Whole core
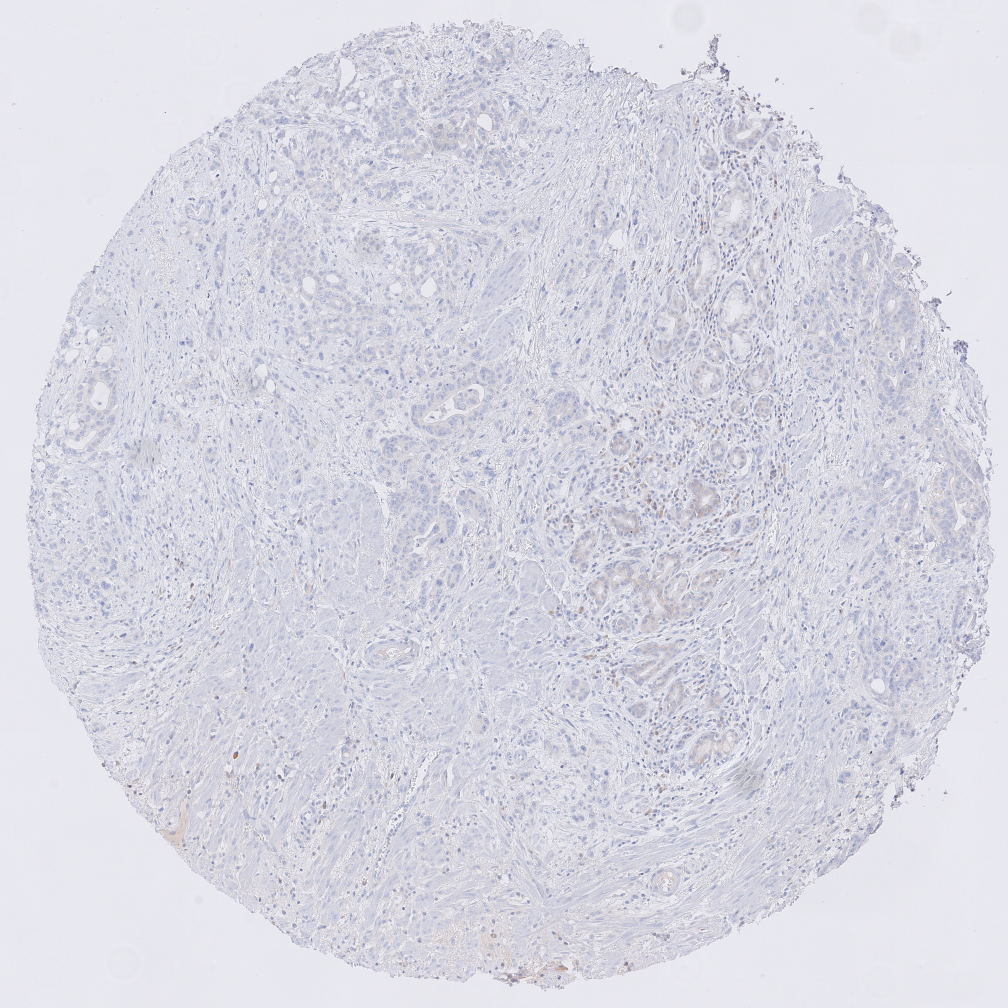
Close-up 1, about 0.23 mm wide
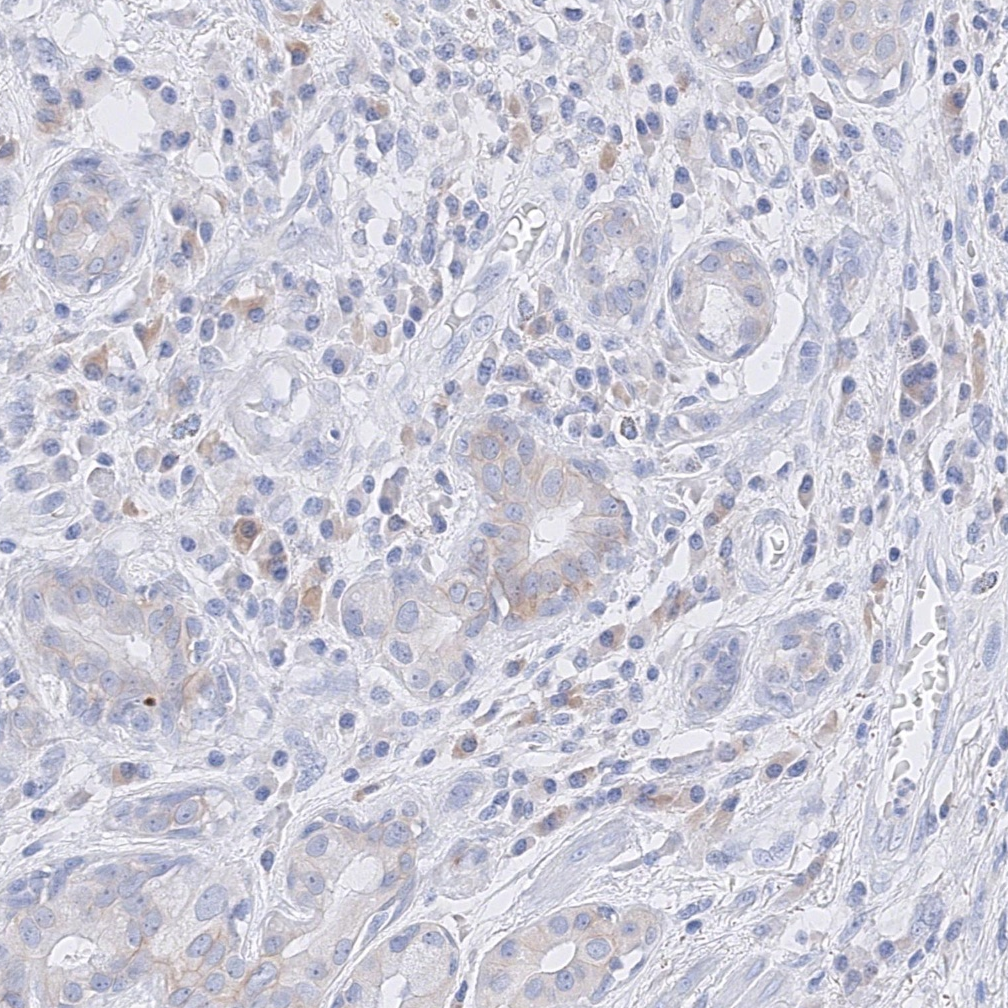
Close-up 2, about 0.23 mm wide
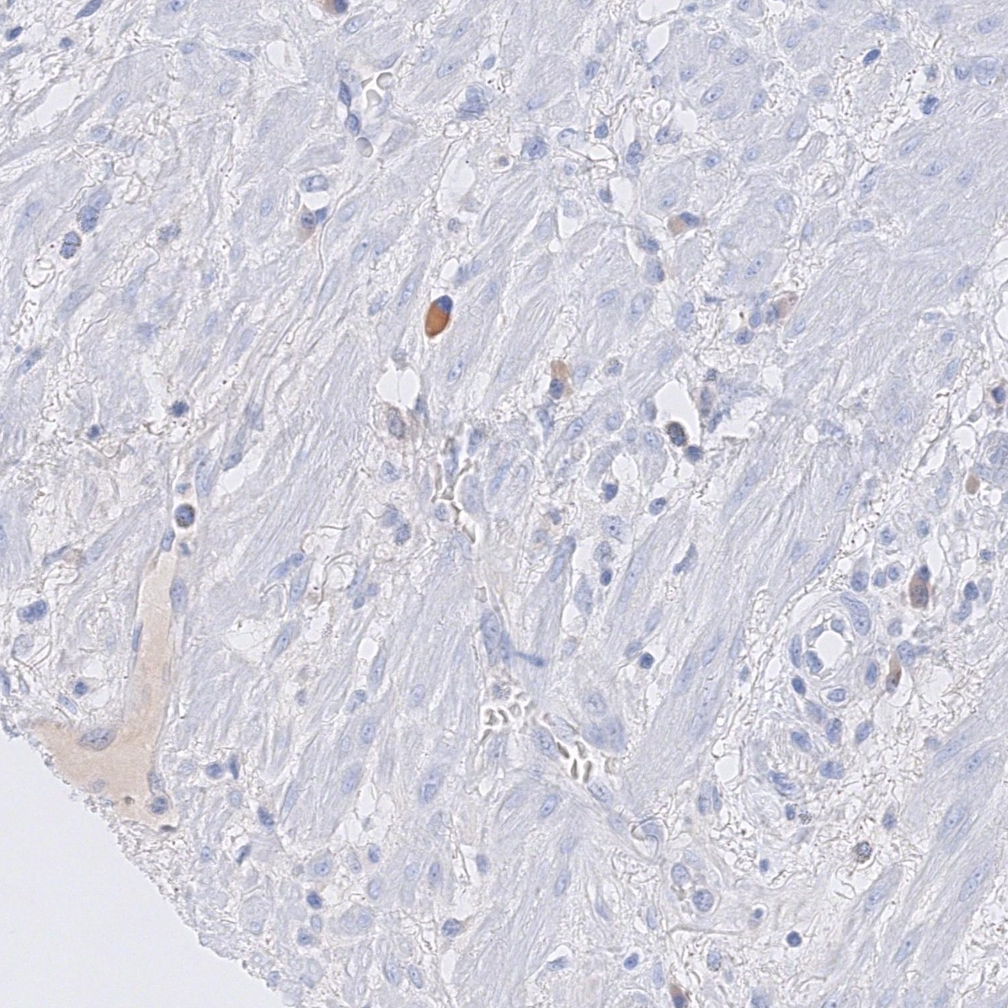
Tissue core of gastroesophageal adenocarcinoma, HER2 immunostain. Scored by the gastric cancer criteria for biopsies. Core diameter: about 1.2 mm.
The core is HER2-negative.